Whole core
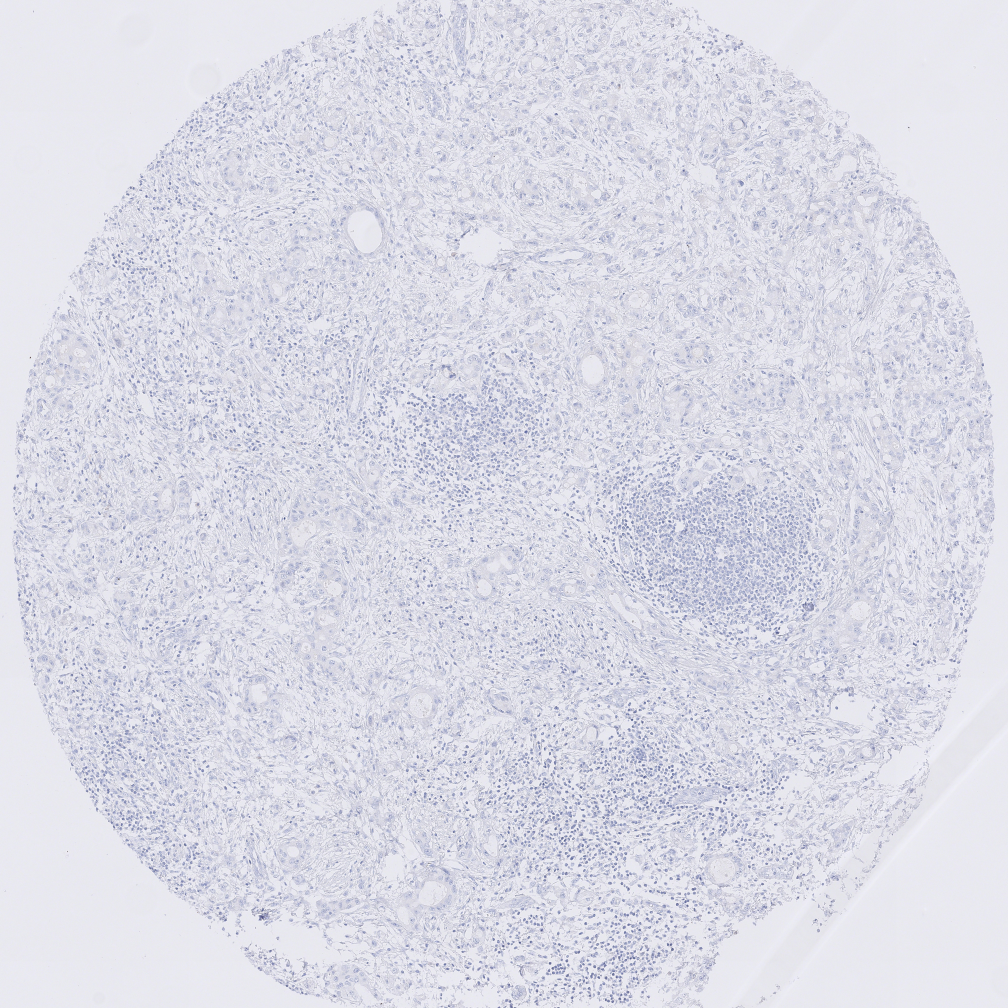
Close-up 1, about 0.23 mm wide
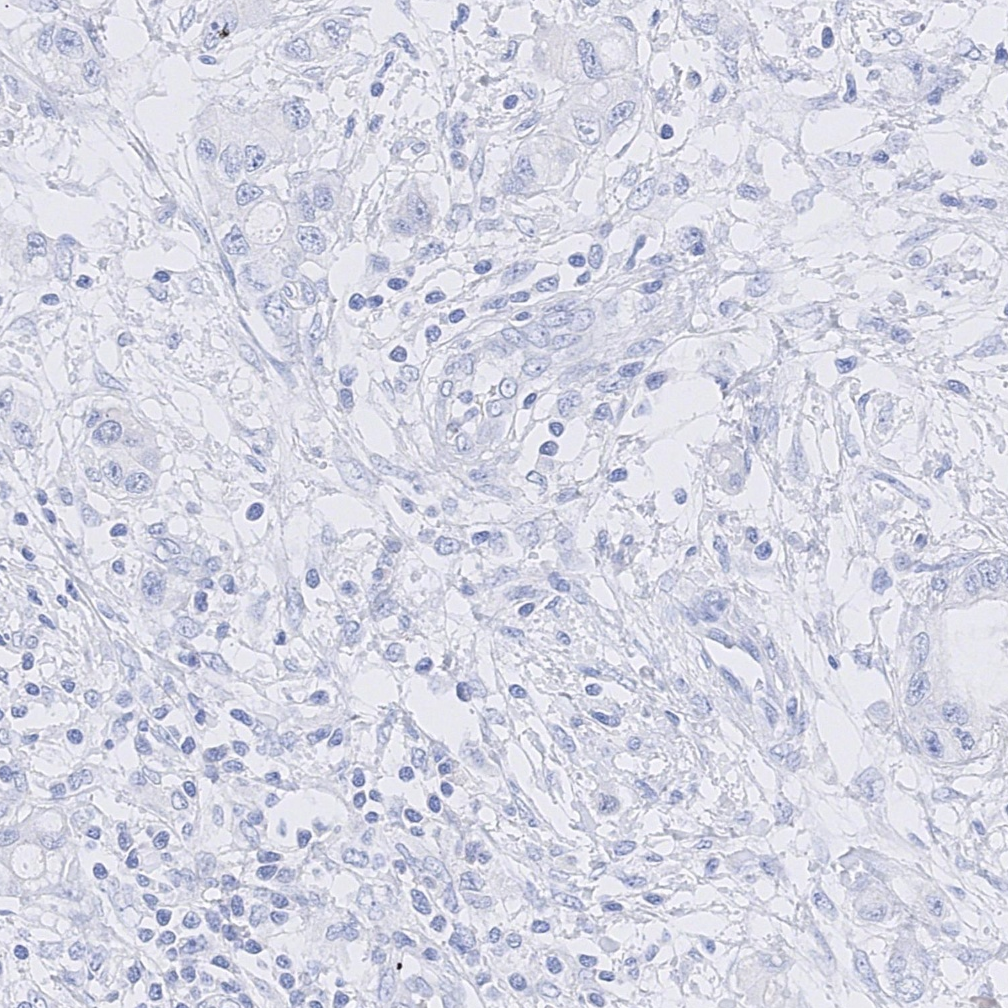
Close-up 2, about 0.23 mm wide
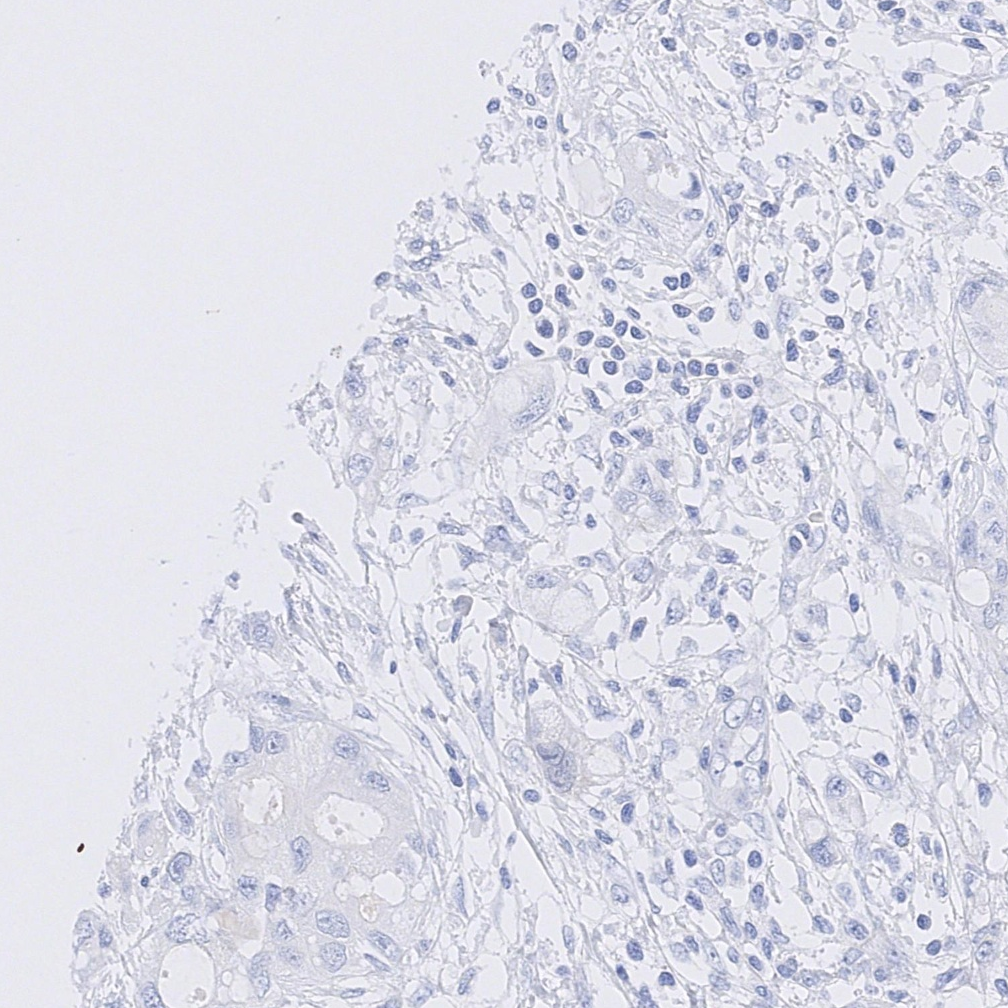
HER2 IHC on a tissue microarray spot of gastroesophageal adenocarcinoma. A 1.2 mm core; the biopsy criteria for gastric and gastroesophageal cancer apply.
HER2 status: negative